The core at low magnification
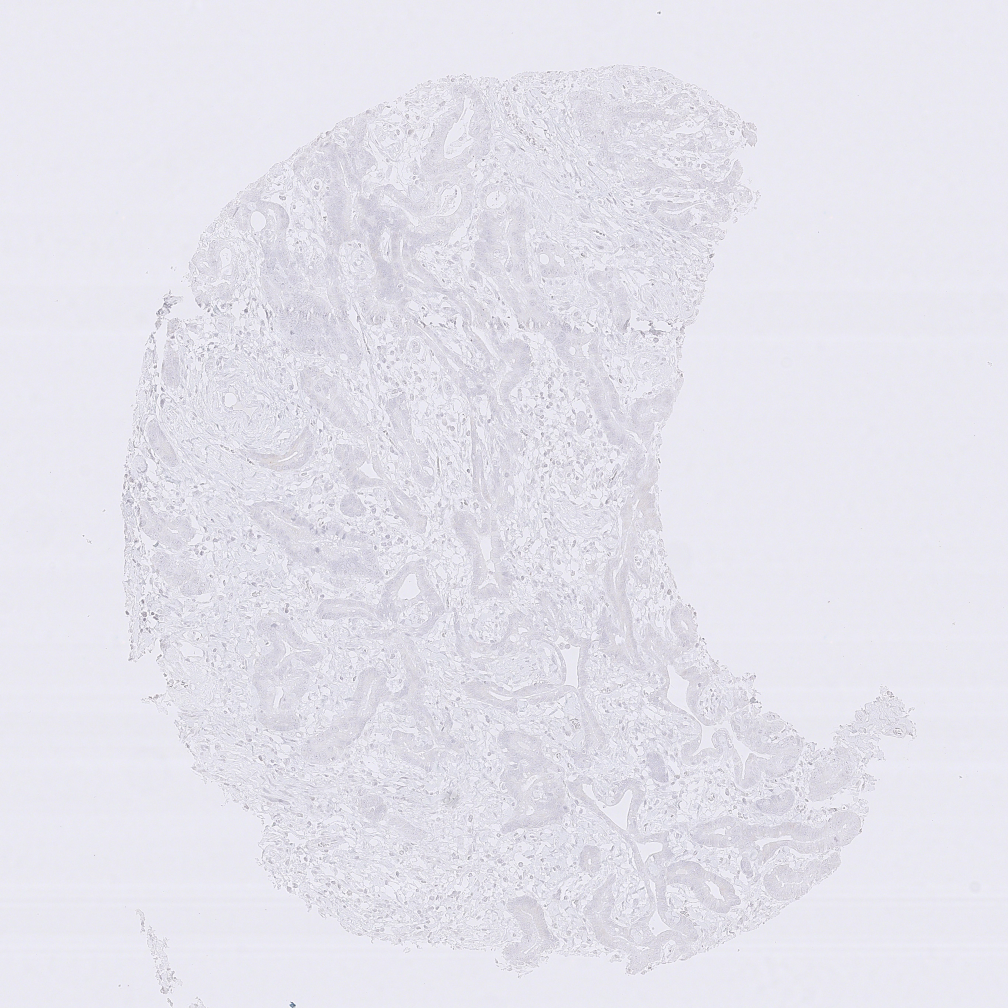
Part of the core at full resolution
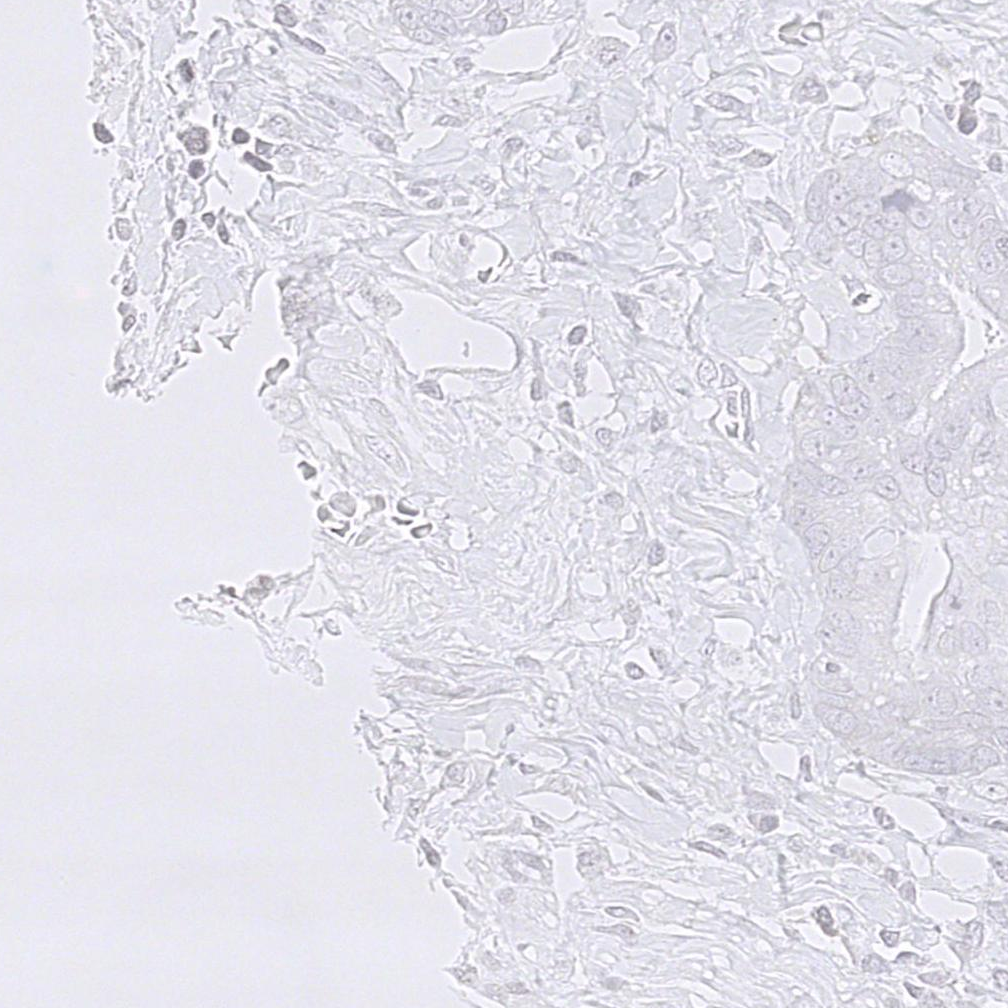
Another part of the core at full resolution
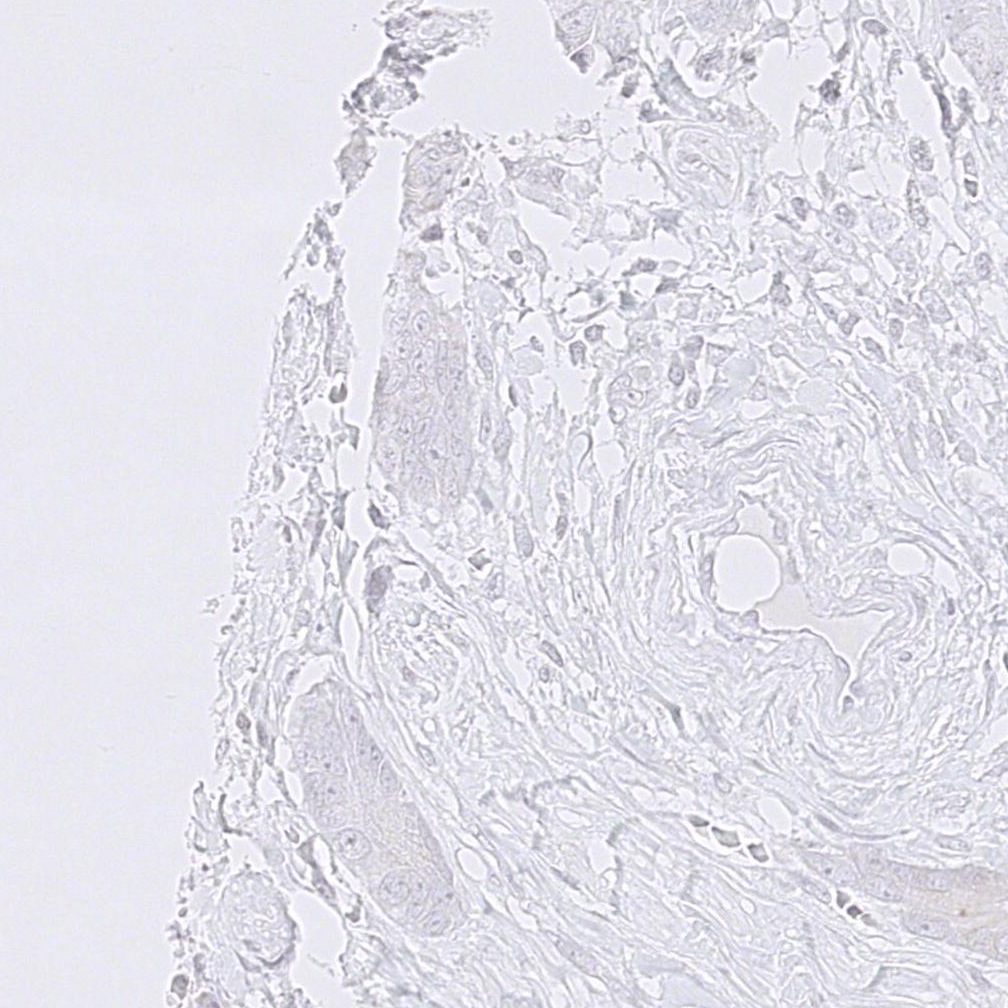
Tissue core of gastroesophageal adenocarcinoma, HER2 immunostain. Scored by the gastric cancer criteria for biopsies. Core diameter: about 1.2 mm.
HER2 score: 0
Interpretation: negative